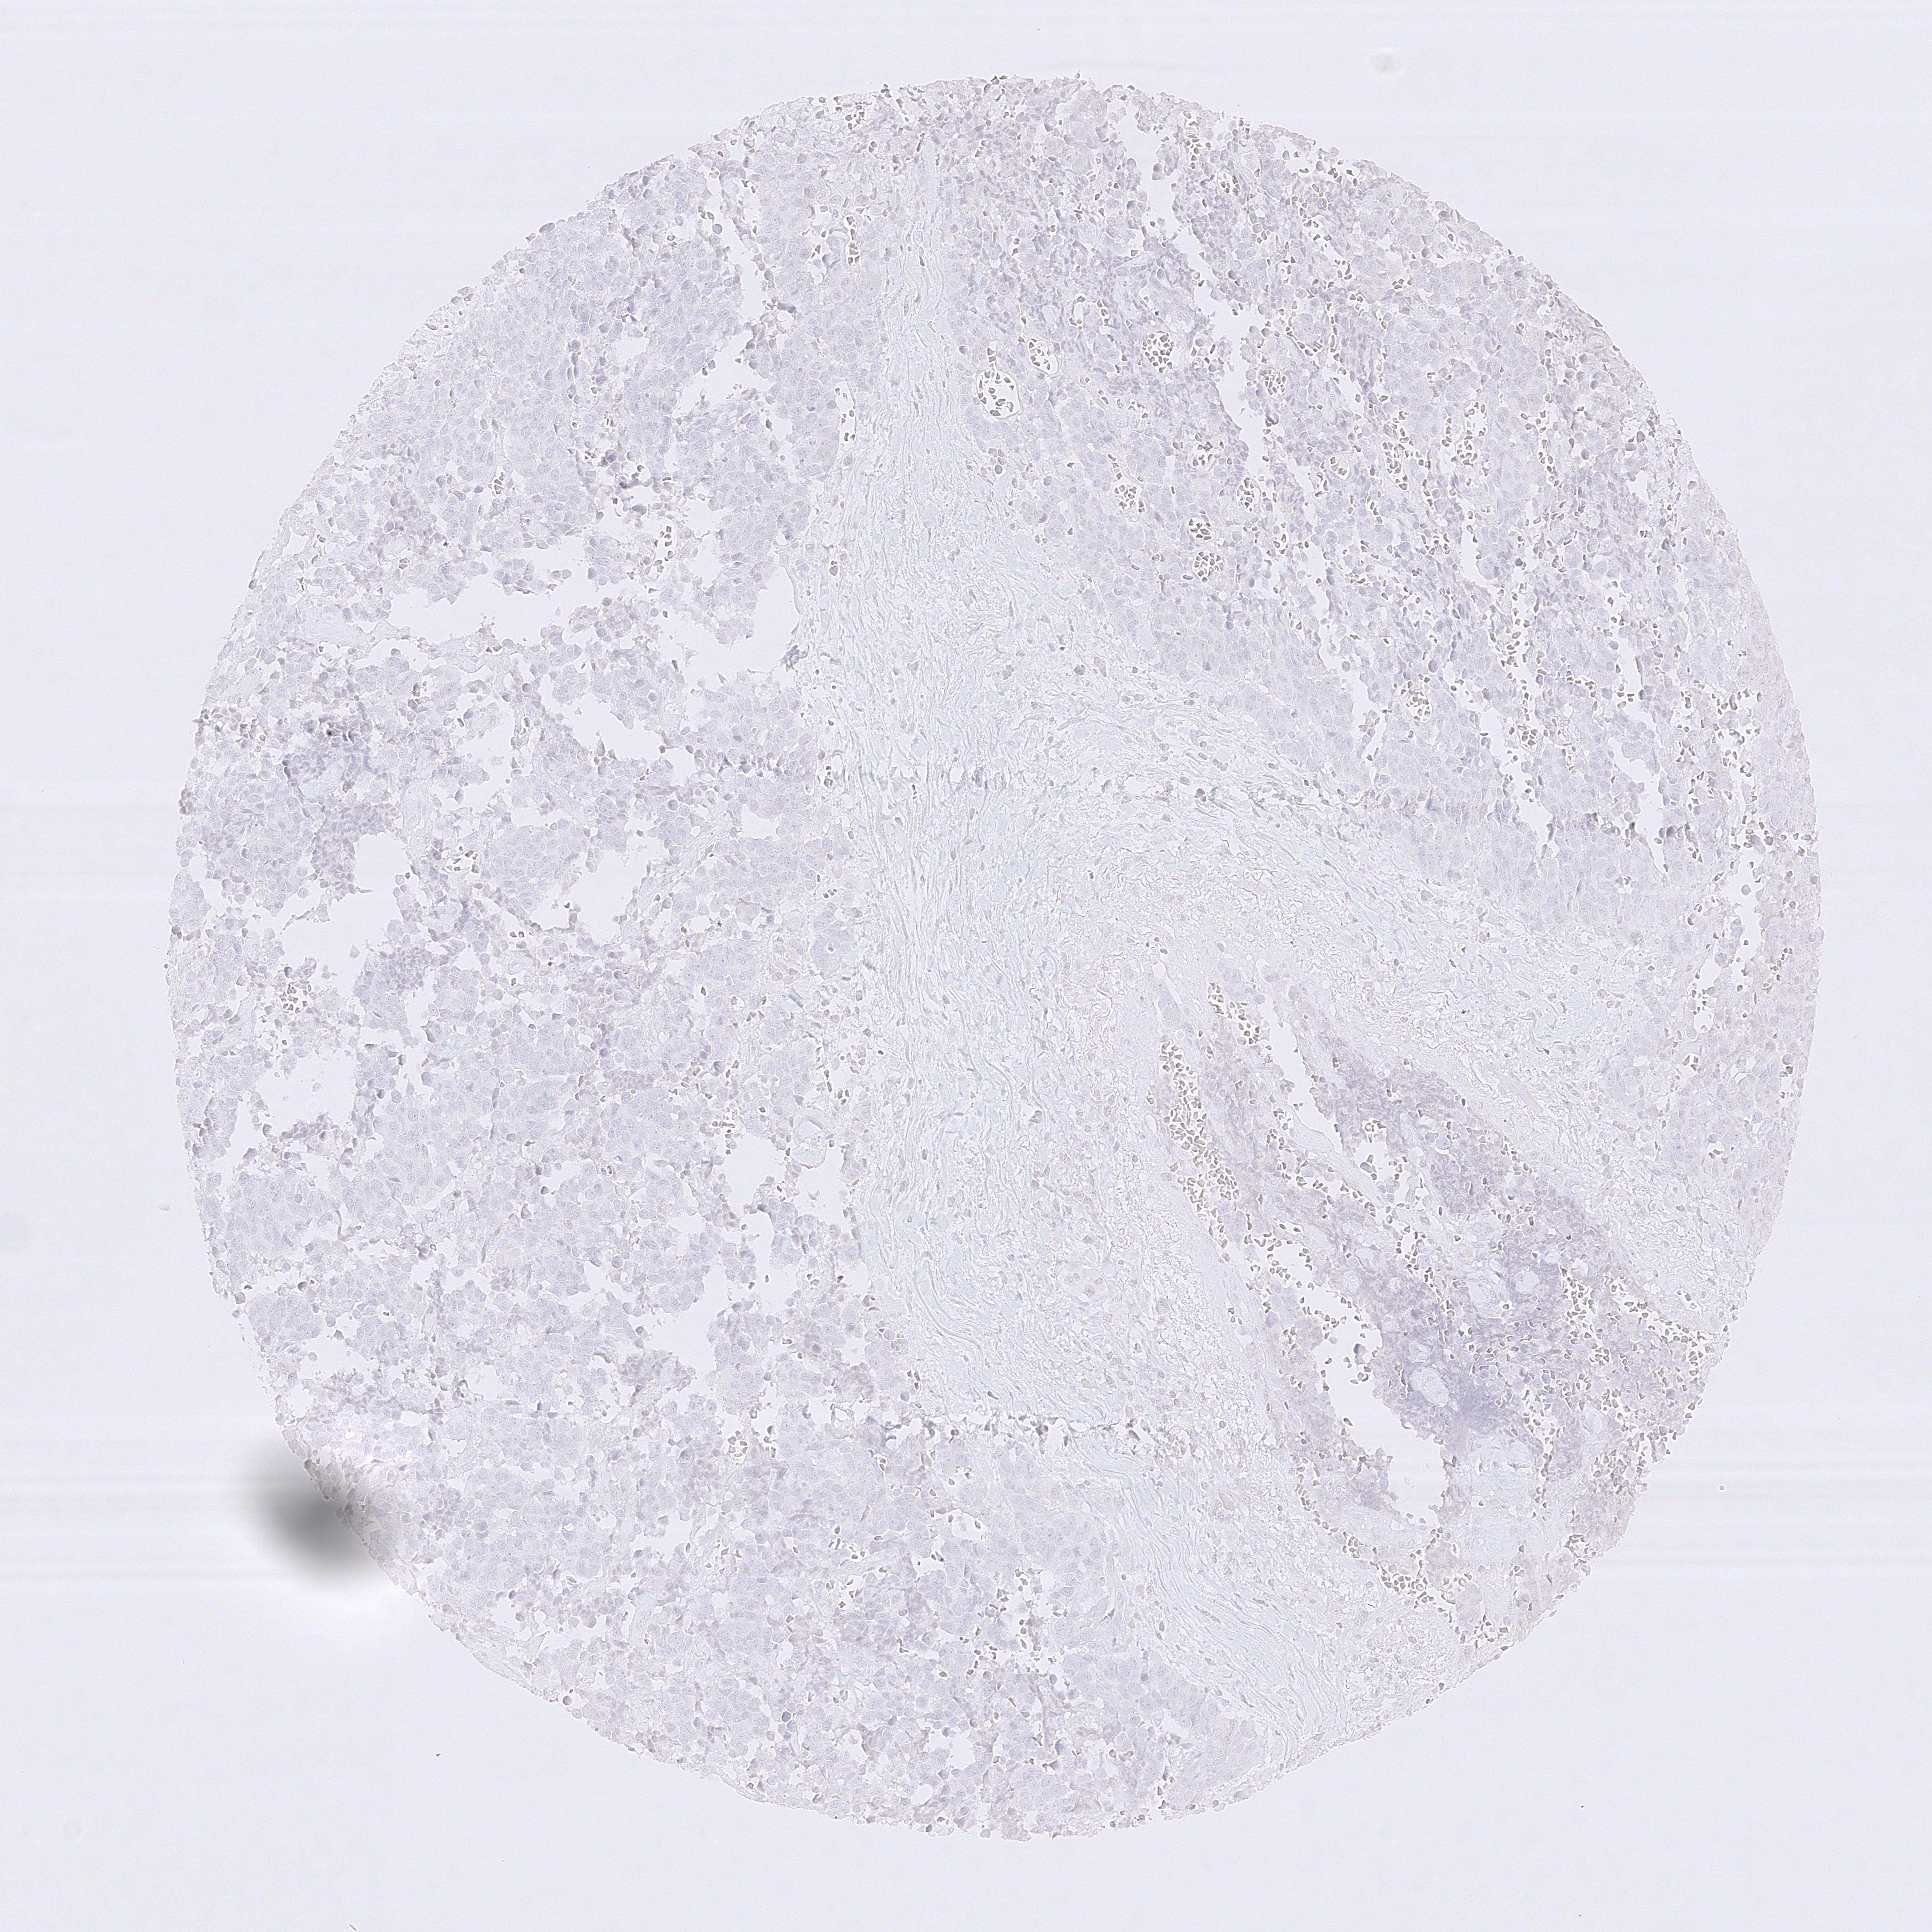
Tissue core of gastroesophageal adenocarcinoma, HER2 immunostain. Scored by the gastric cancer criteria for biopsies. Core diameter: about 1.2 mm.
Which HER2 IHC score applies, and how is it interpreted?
HER2 IHC score: 0, negative. This score means no group of 5 or more tumor cells with membrane staining.